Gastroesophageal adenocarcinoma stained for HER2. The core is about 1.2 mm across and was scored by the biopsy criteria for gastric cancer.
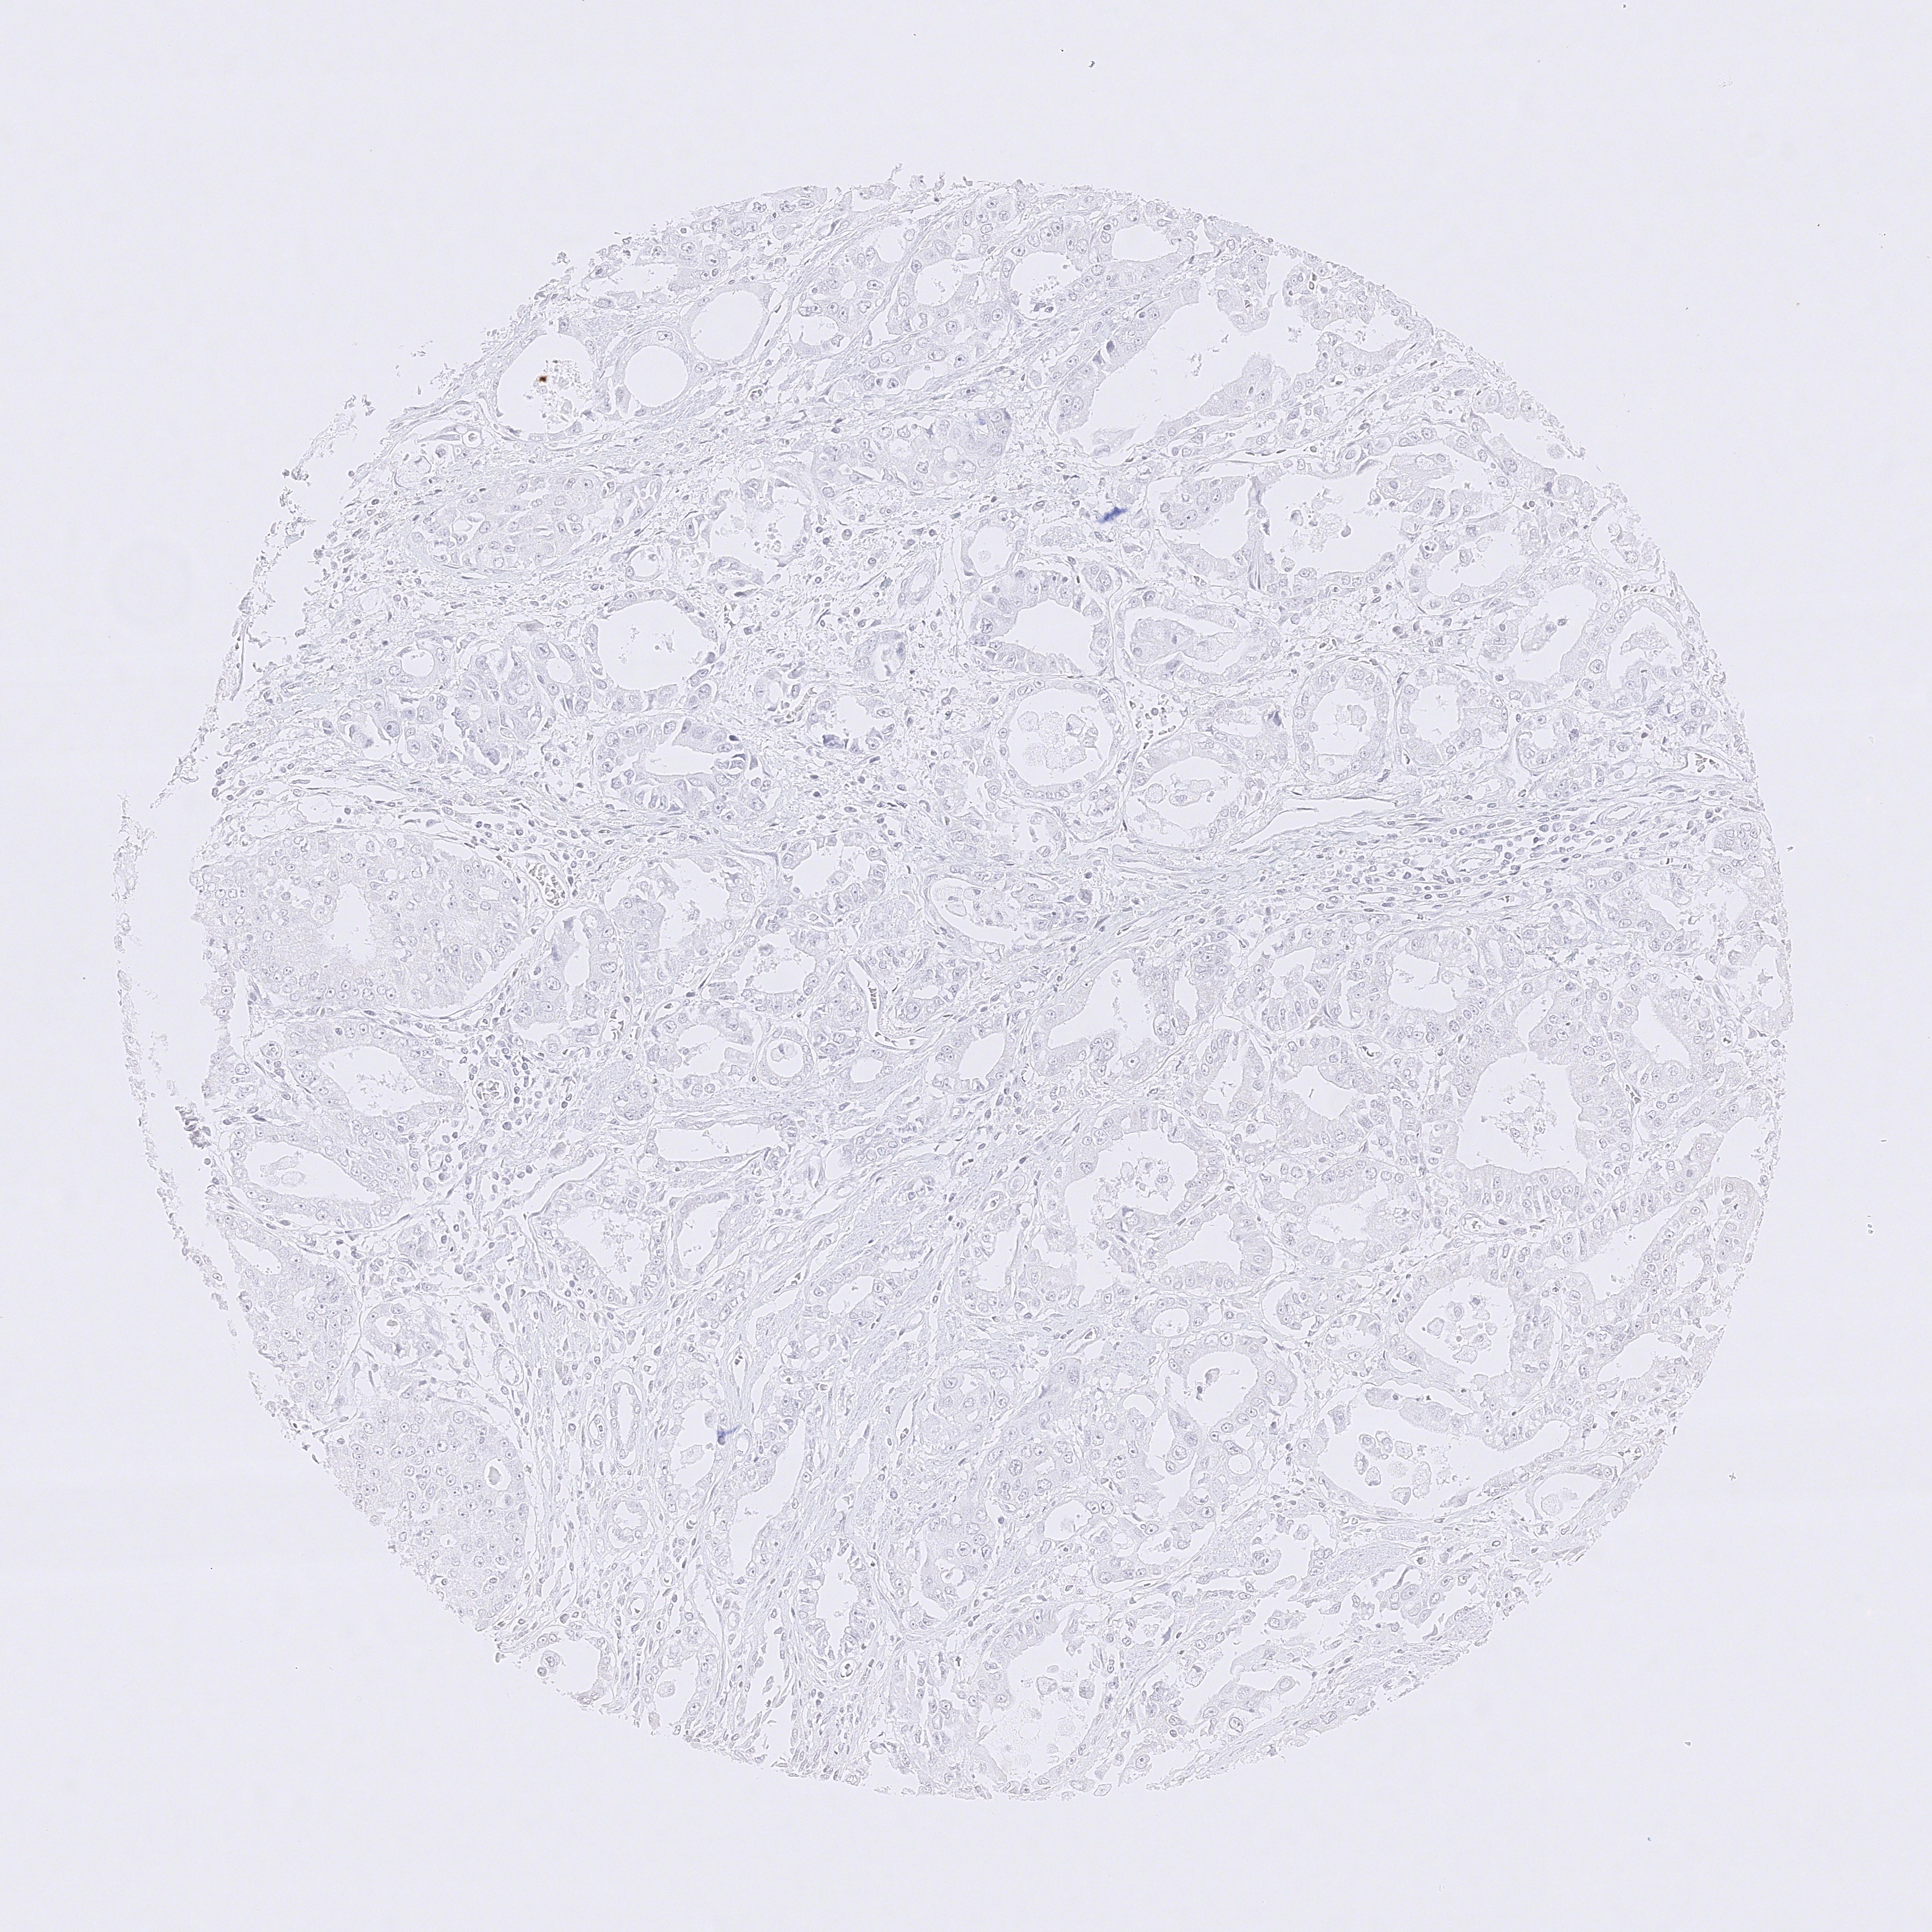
HER2 score 0, negative.